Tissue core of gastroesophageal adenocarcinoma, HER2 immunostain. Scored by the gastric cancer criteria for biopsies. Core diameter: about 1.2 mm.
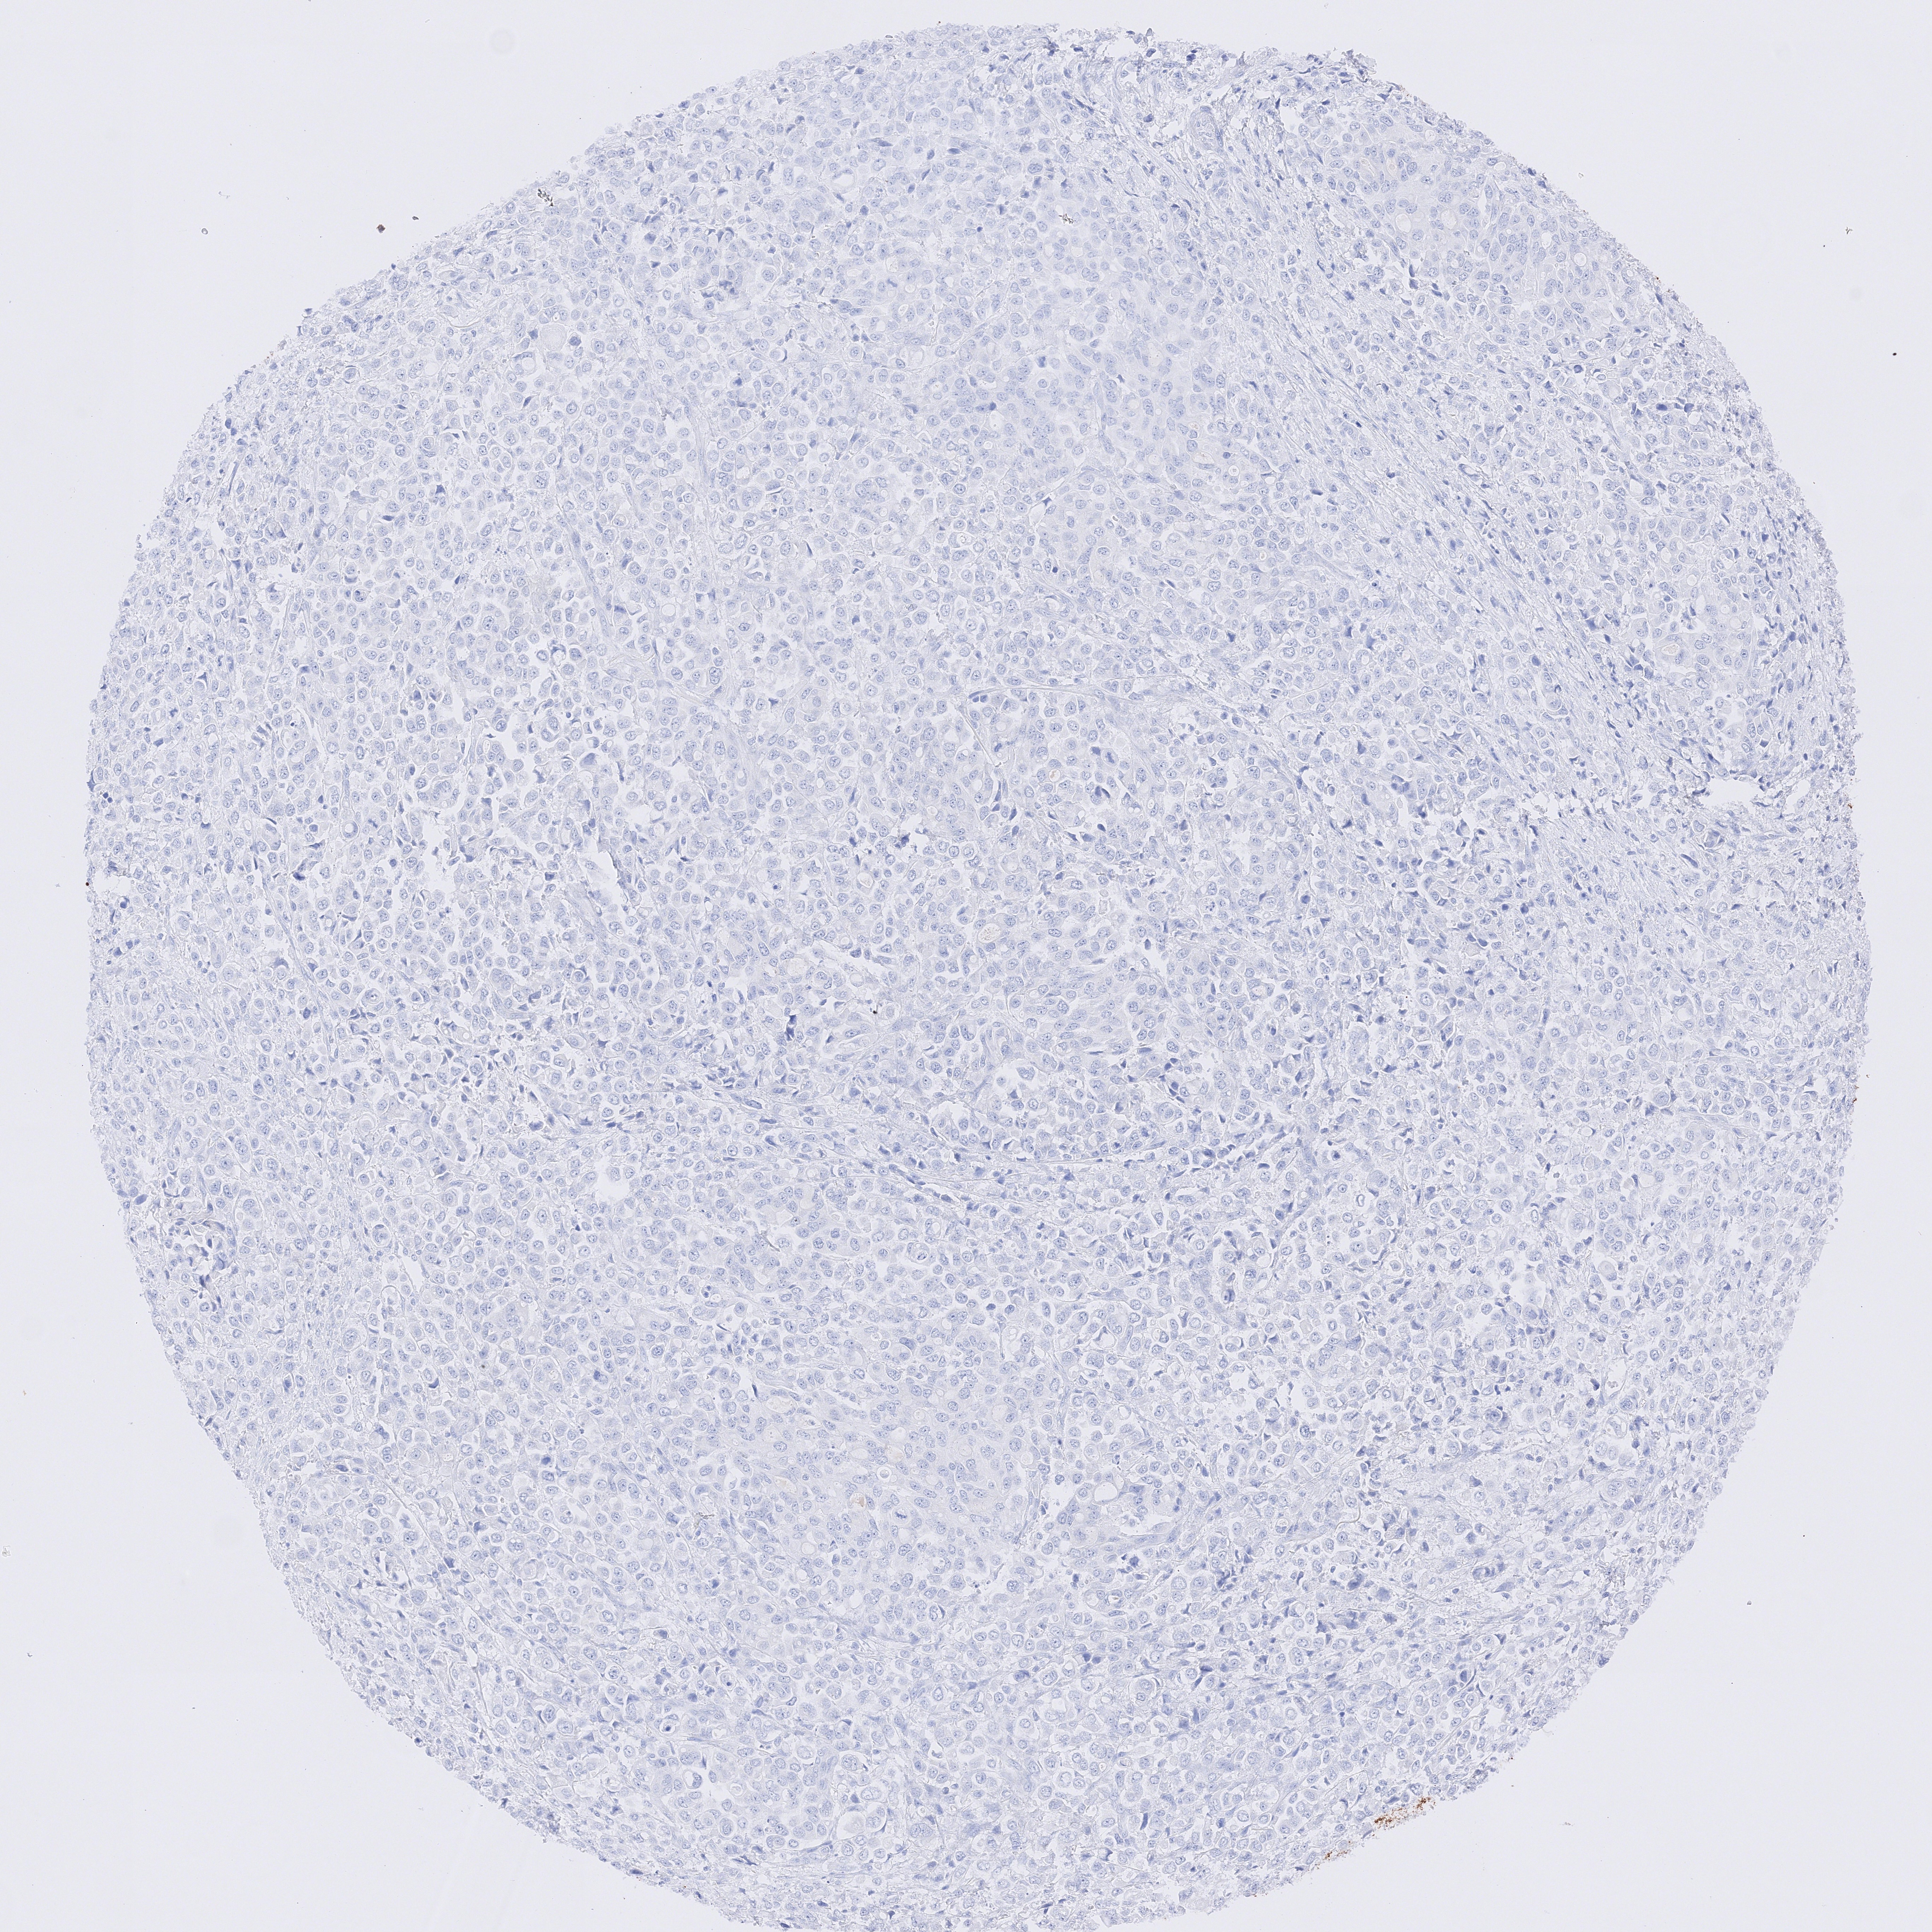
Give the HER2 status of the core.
This core's HER2 status is negative.